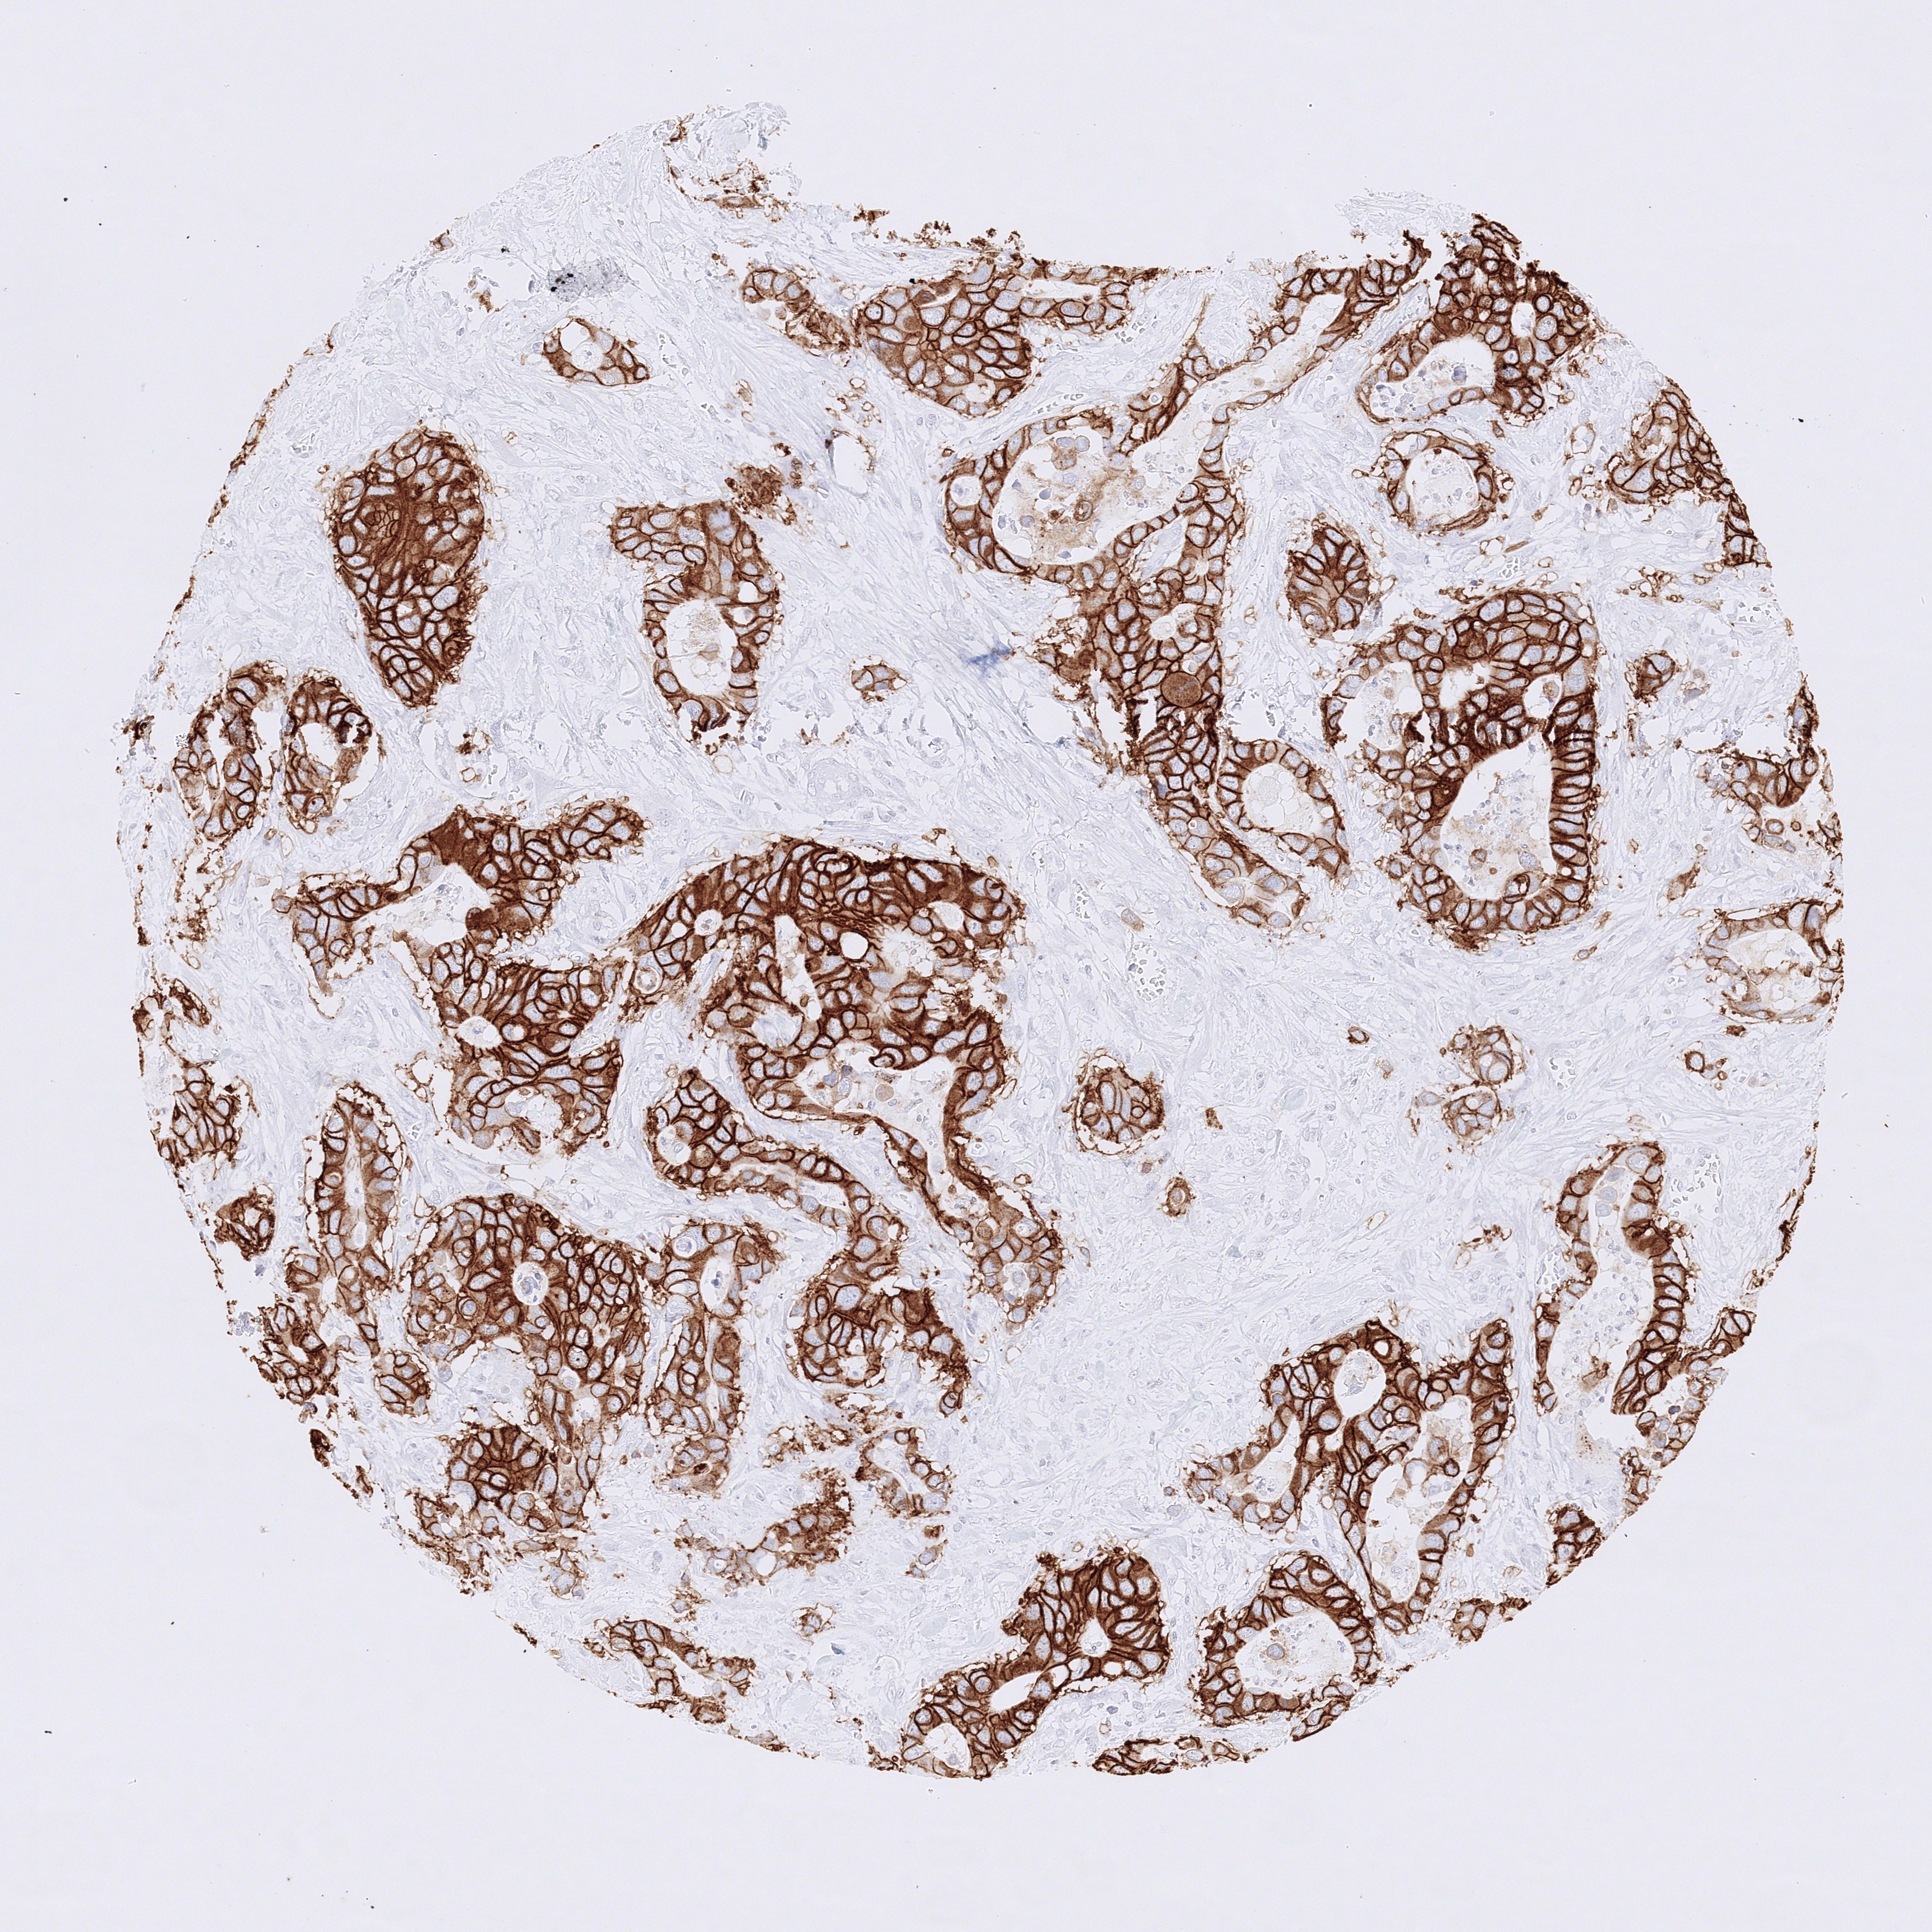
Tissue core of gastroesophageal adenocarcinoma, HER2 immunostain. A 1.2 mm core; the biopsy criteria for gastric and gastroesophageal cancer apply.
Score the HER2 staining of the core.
Positive for HER2 by immunohistochemistry (score 3+).